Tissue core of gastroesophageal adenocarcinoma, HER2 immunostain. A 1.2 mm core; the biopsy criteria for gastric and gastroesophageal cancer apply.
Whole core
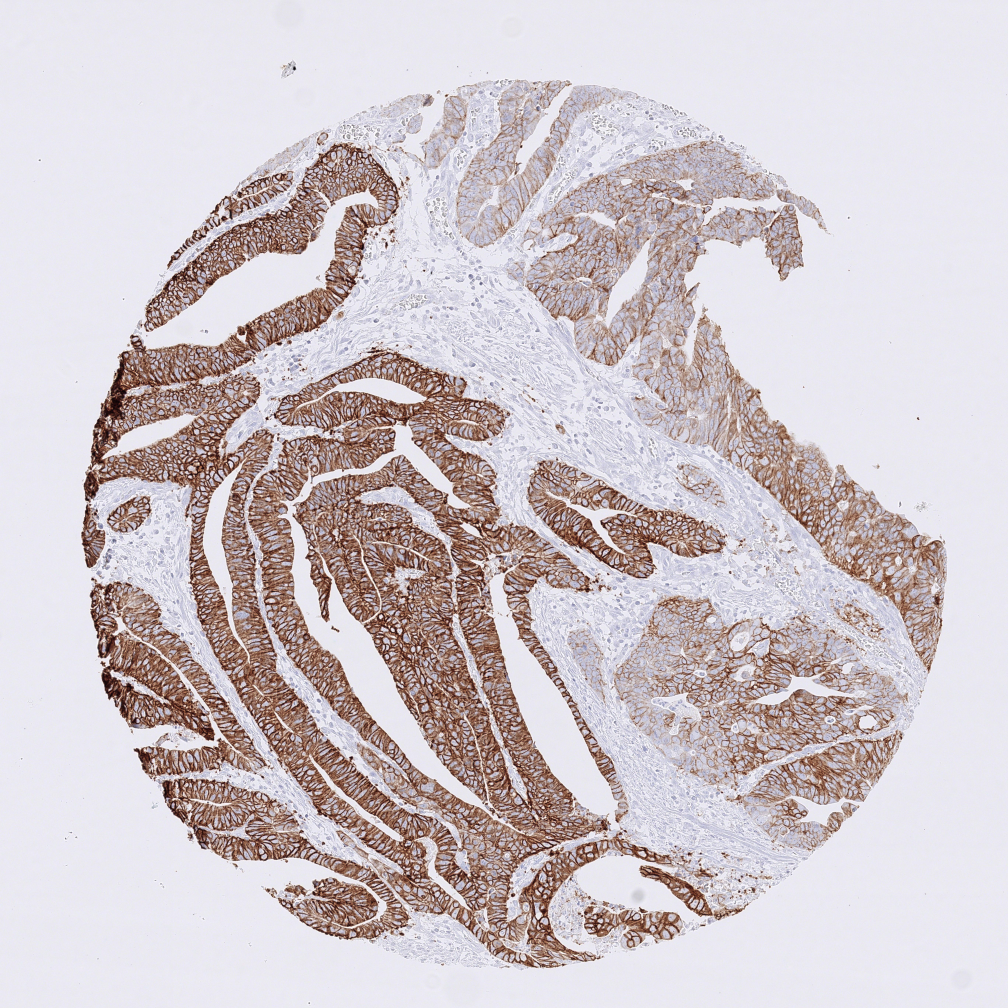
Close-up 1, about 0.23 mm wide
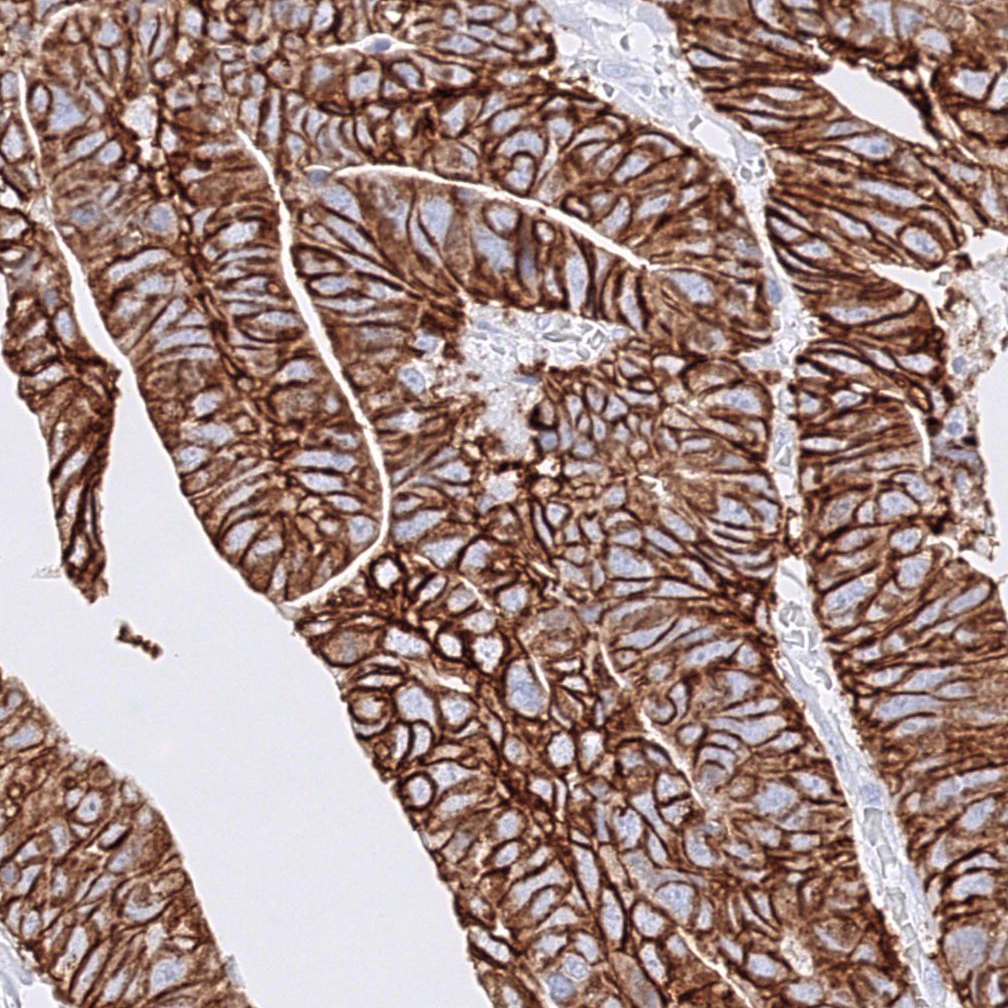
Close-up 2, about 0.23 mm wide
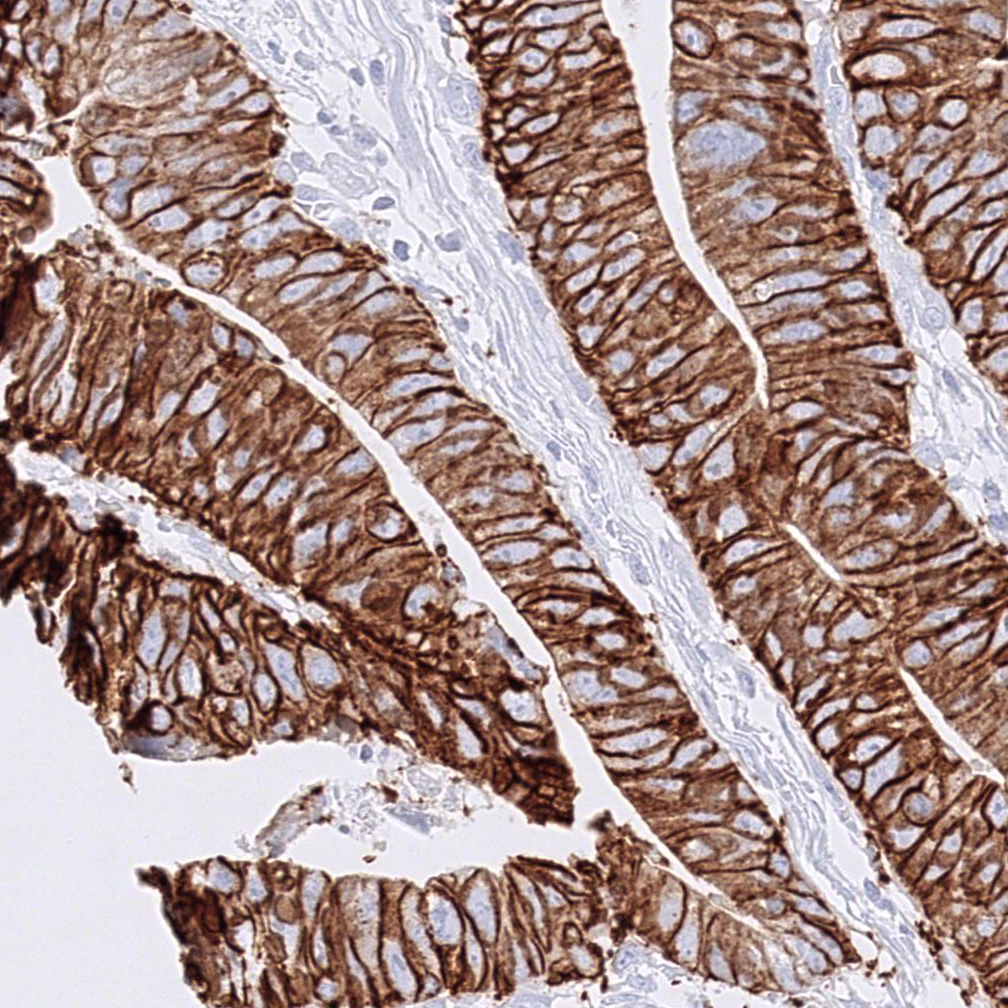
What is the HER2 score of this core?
HER2 IHC score 3+, defined as a cluster of 5 or more tumor cells with strong membrane staining, complete, basolateral or lateral. The result is positive.